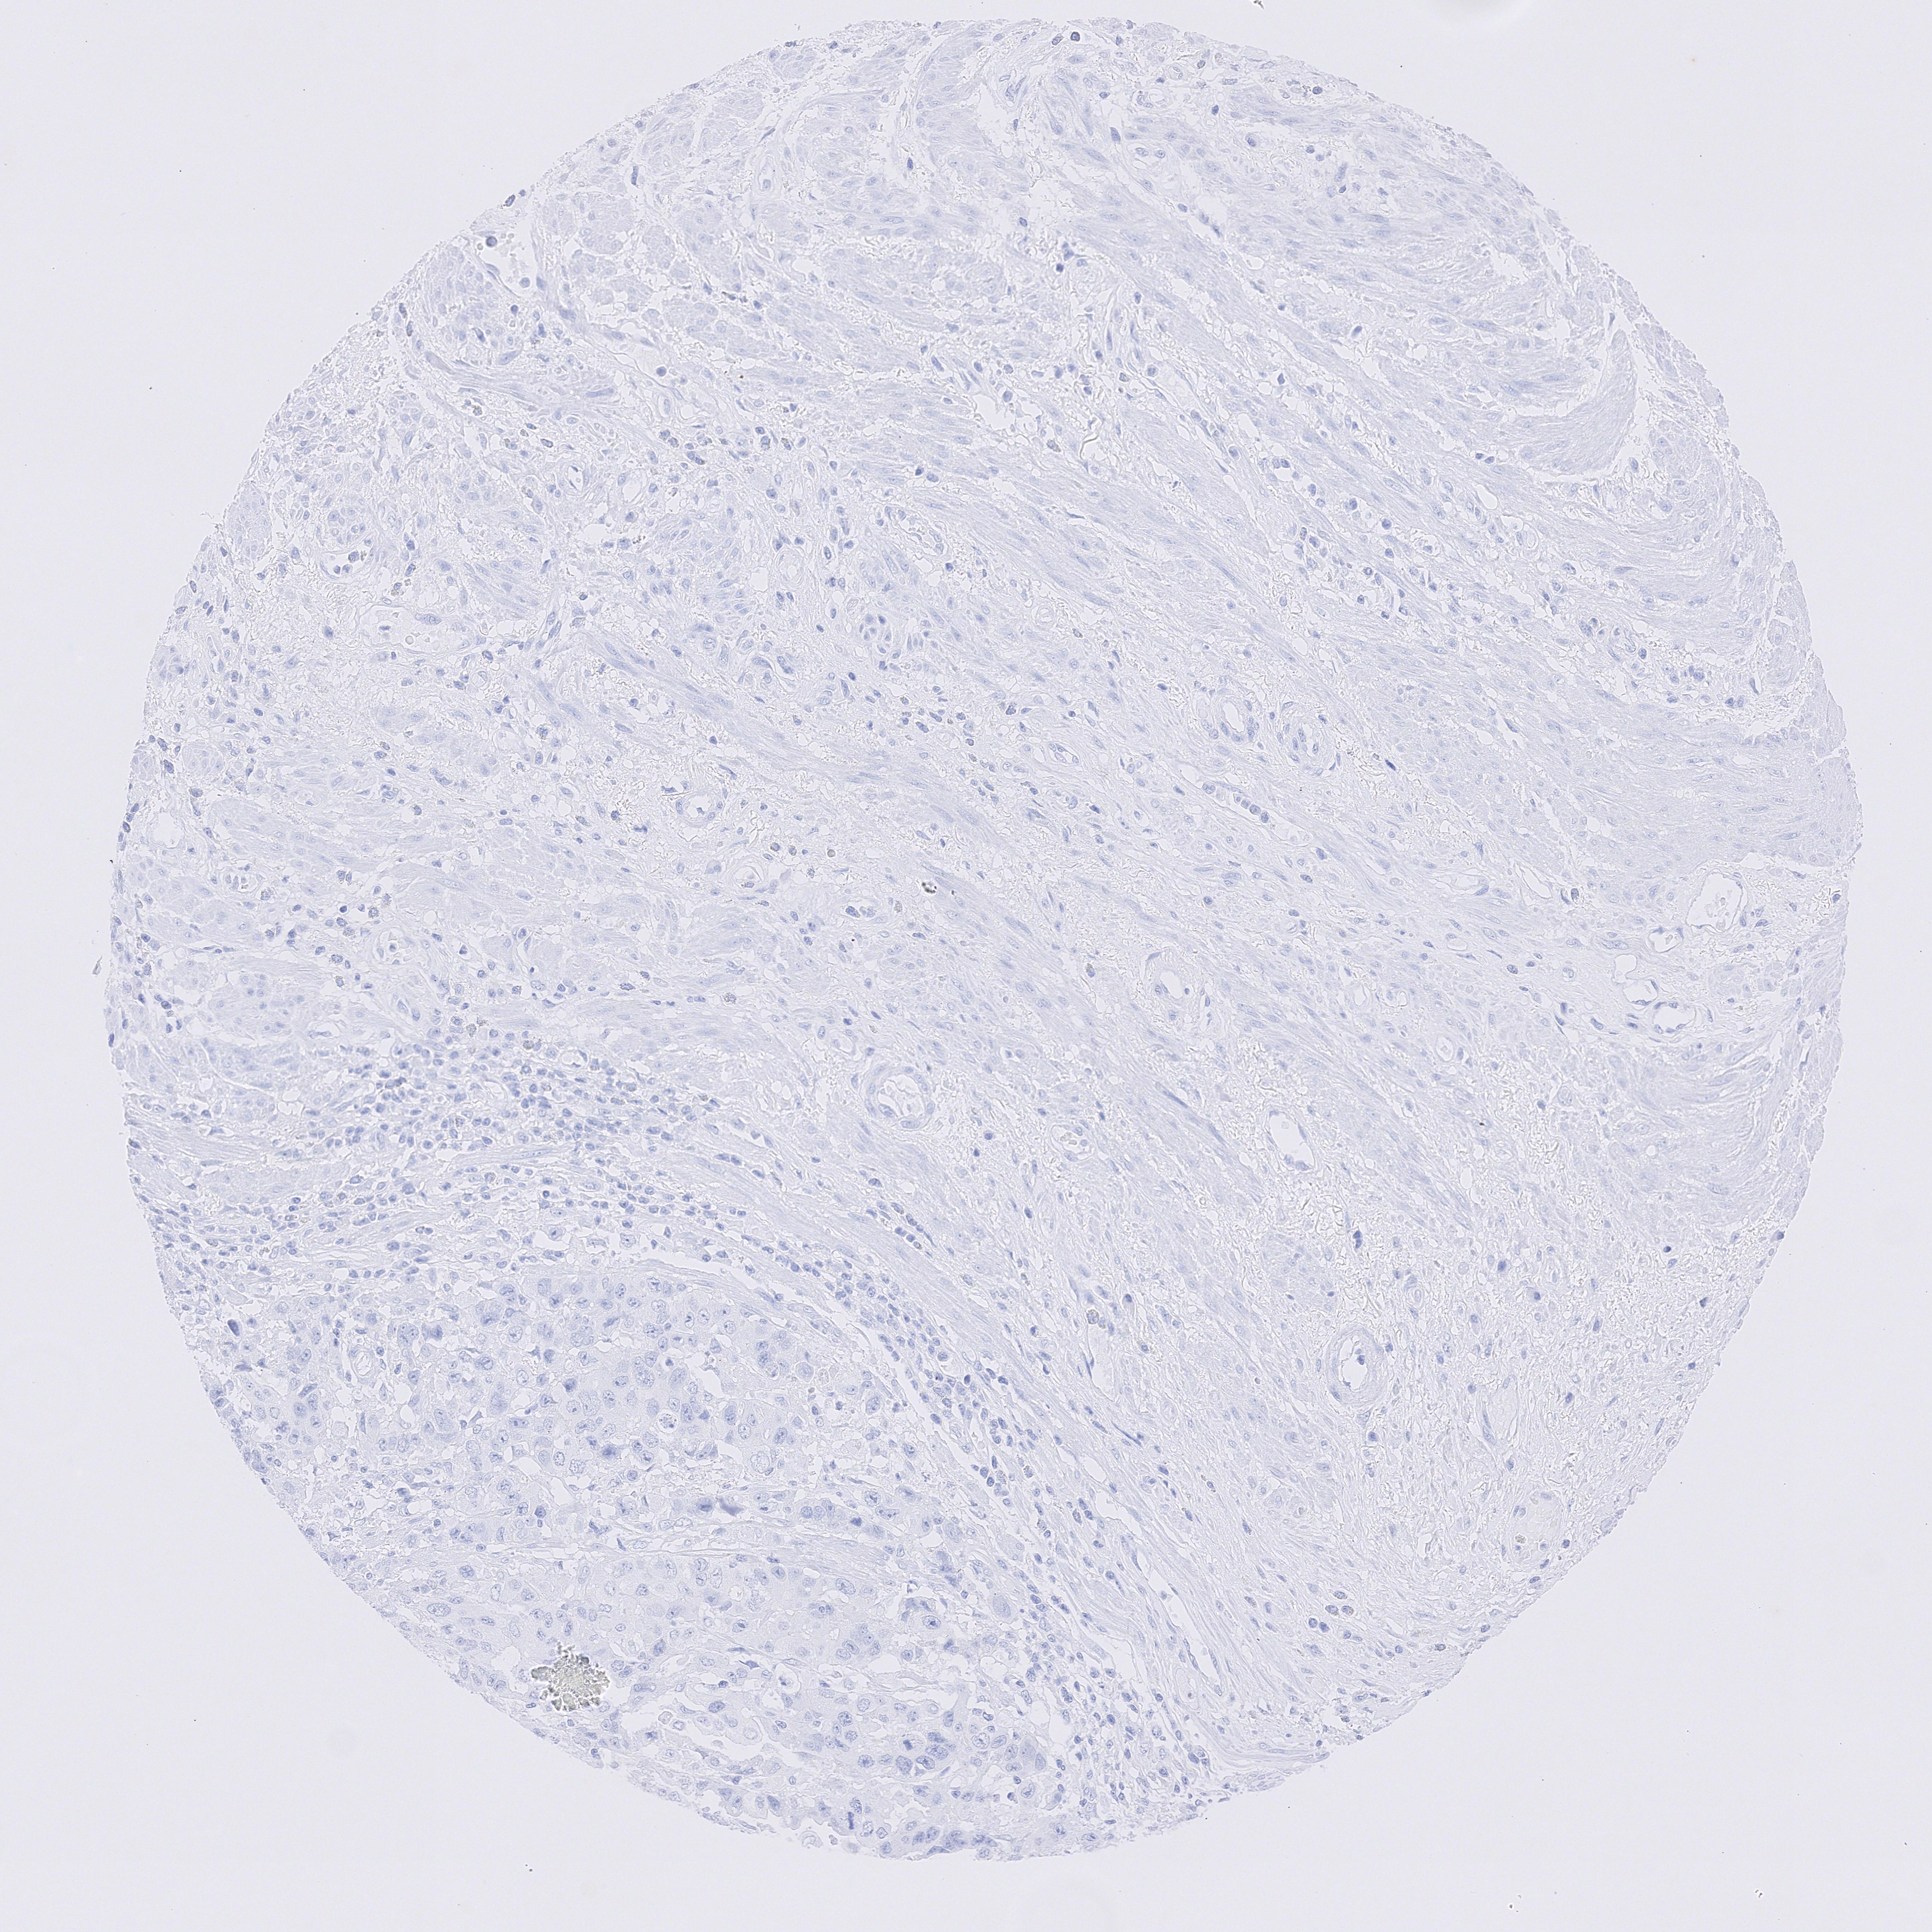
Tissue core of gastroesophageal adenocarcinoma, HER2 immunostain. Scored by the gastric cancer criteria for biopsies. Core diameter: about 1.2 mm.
IHC score: 0
Interpretation: negative